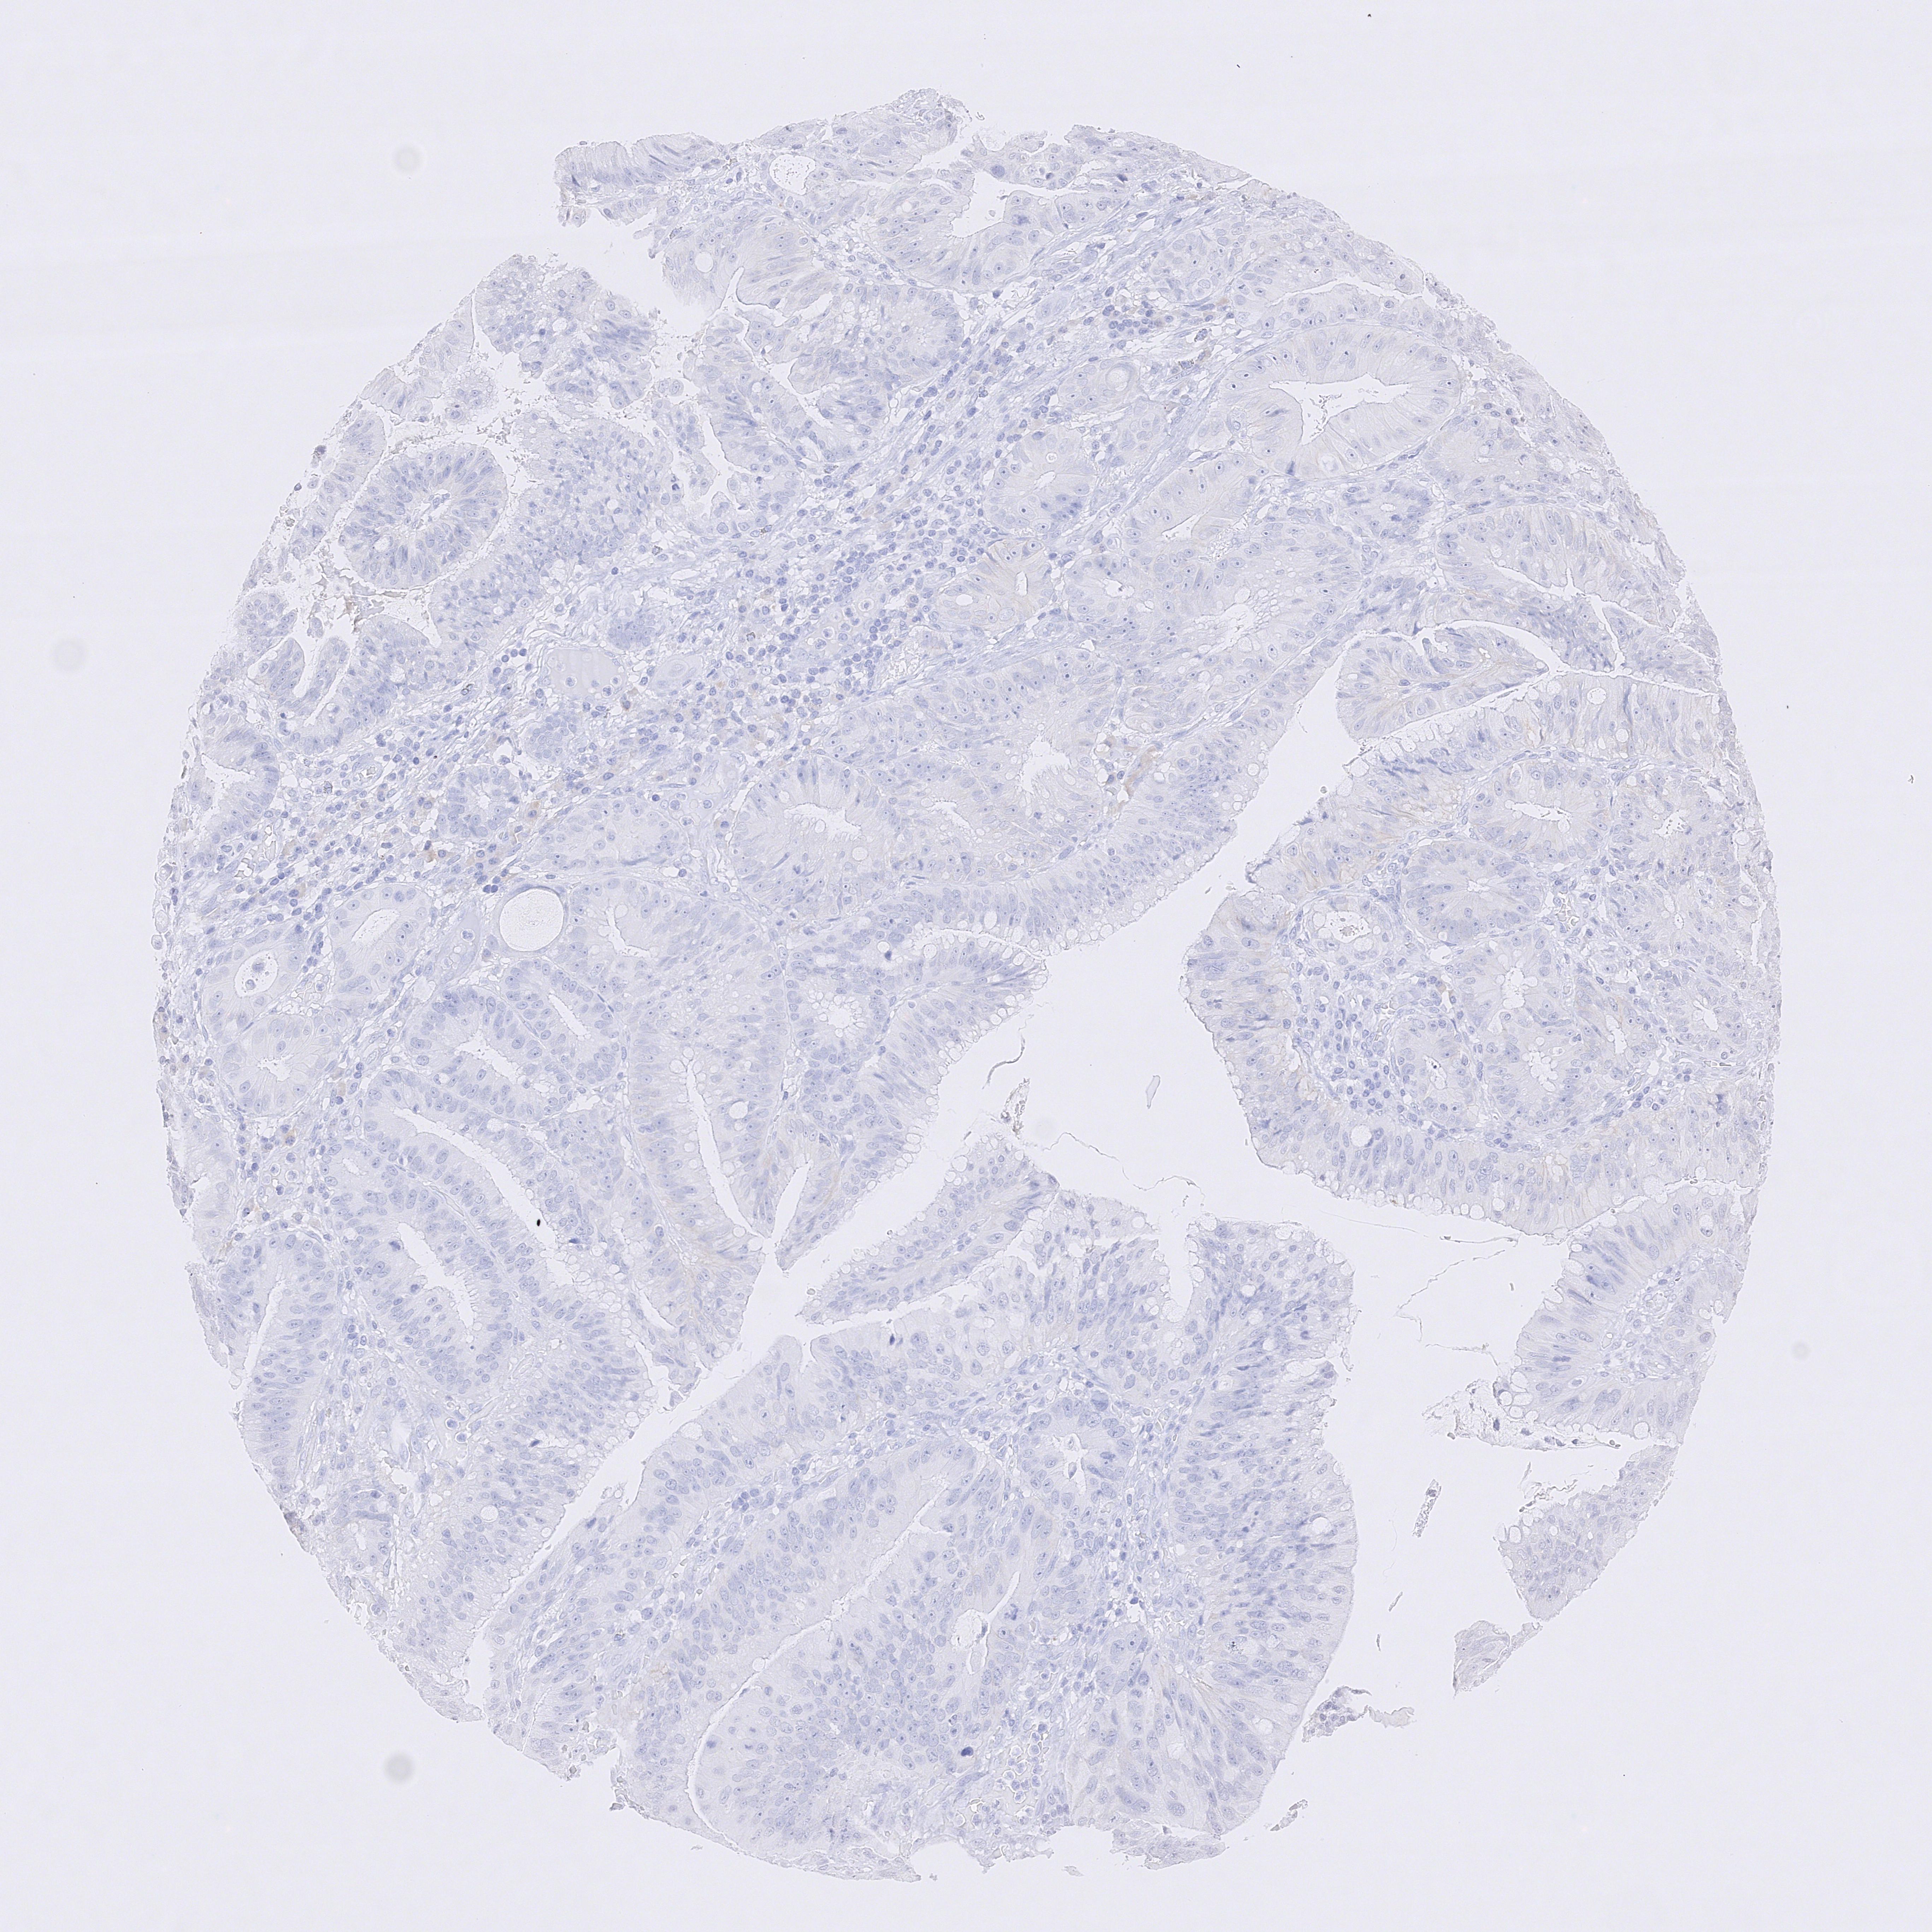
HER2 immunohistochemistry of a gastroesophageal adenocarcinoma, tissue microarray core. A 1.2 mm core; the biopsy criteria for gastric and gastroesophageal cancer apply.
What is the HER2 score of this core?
HER2 IHC score 0, defined as no group of 5 or more tumor cells with membrane staining. The result is negative.